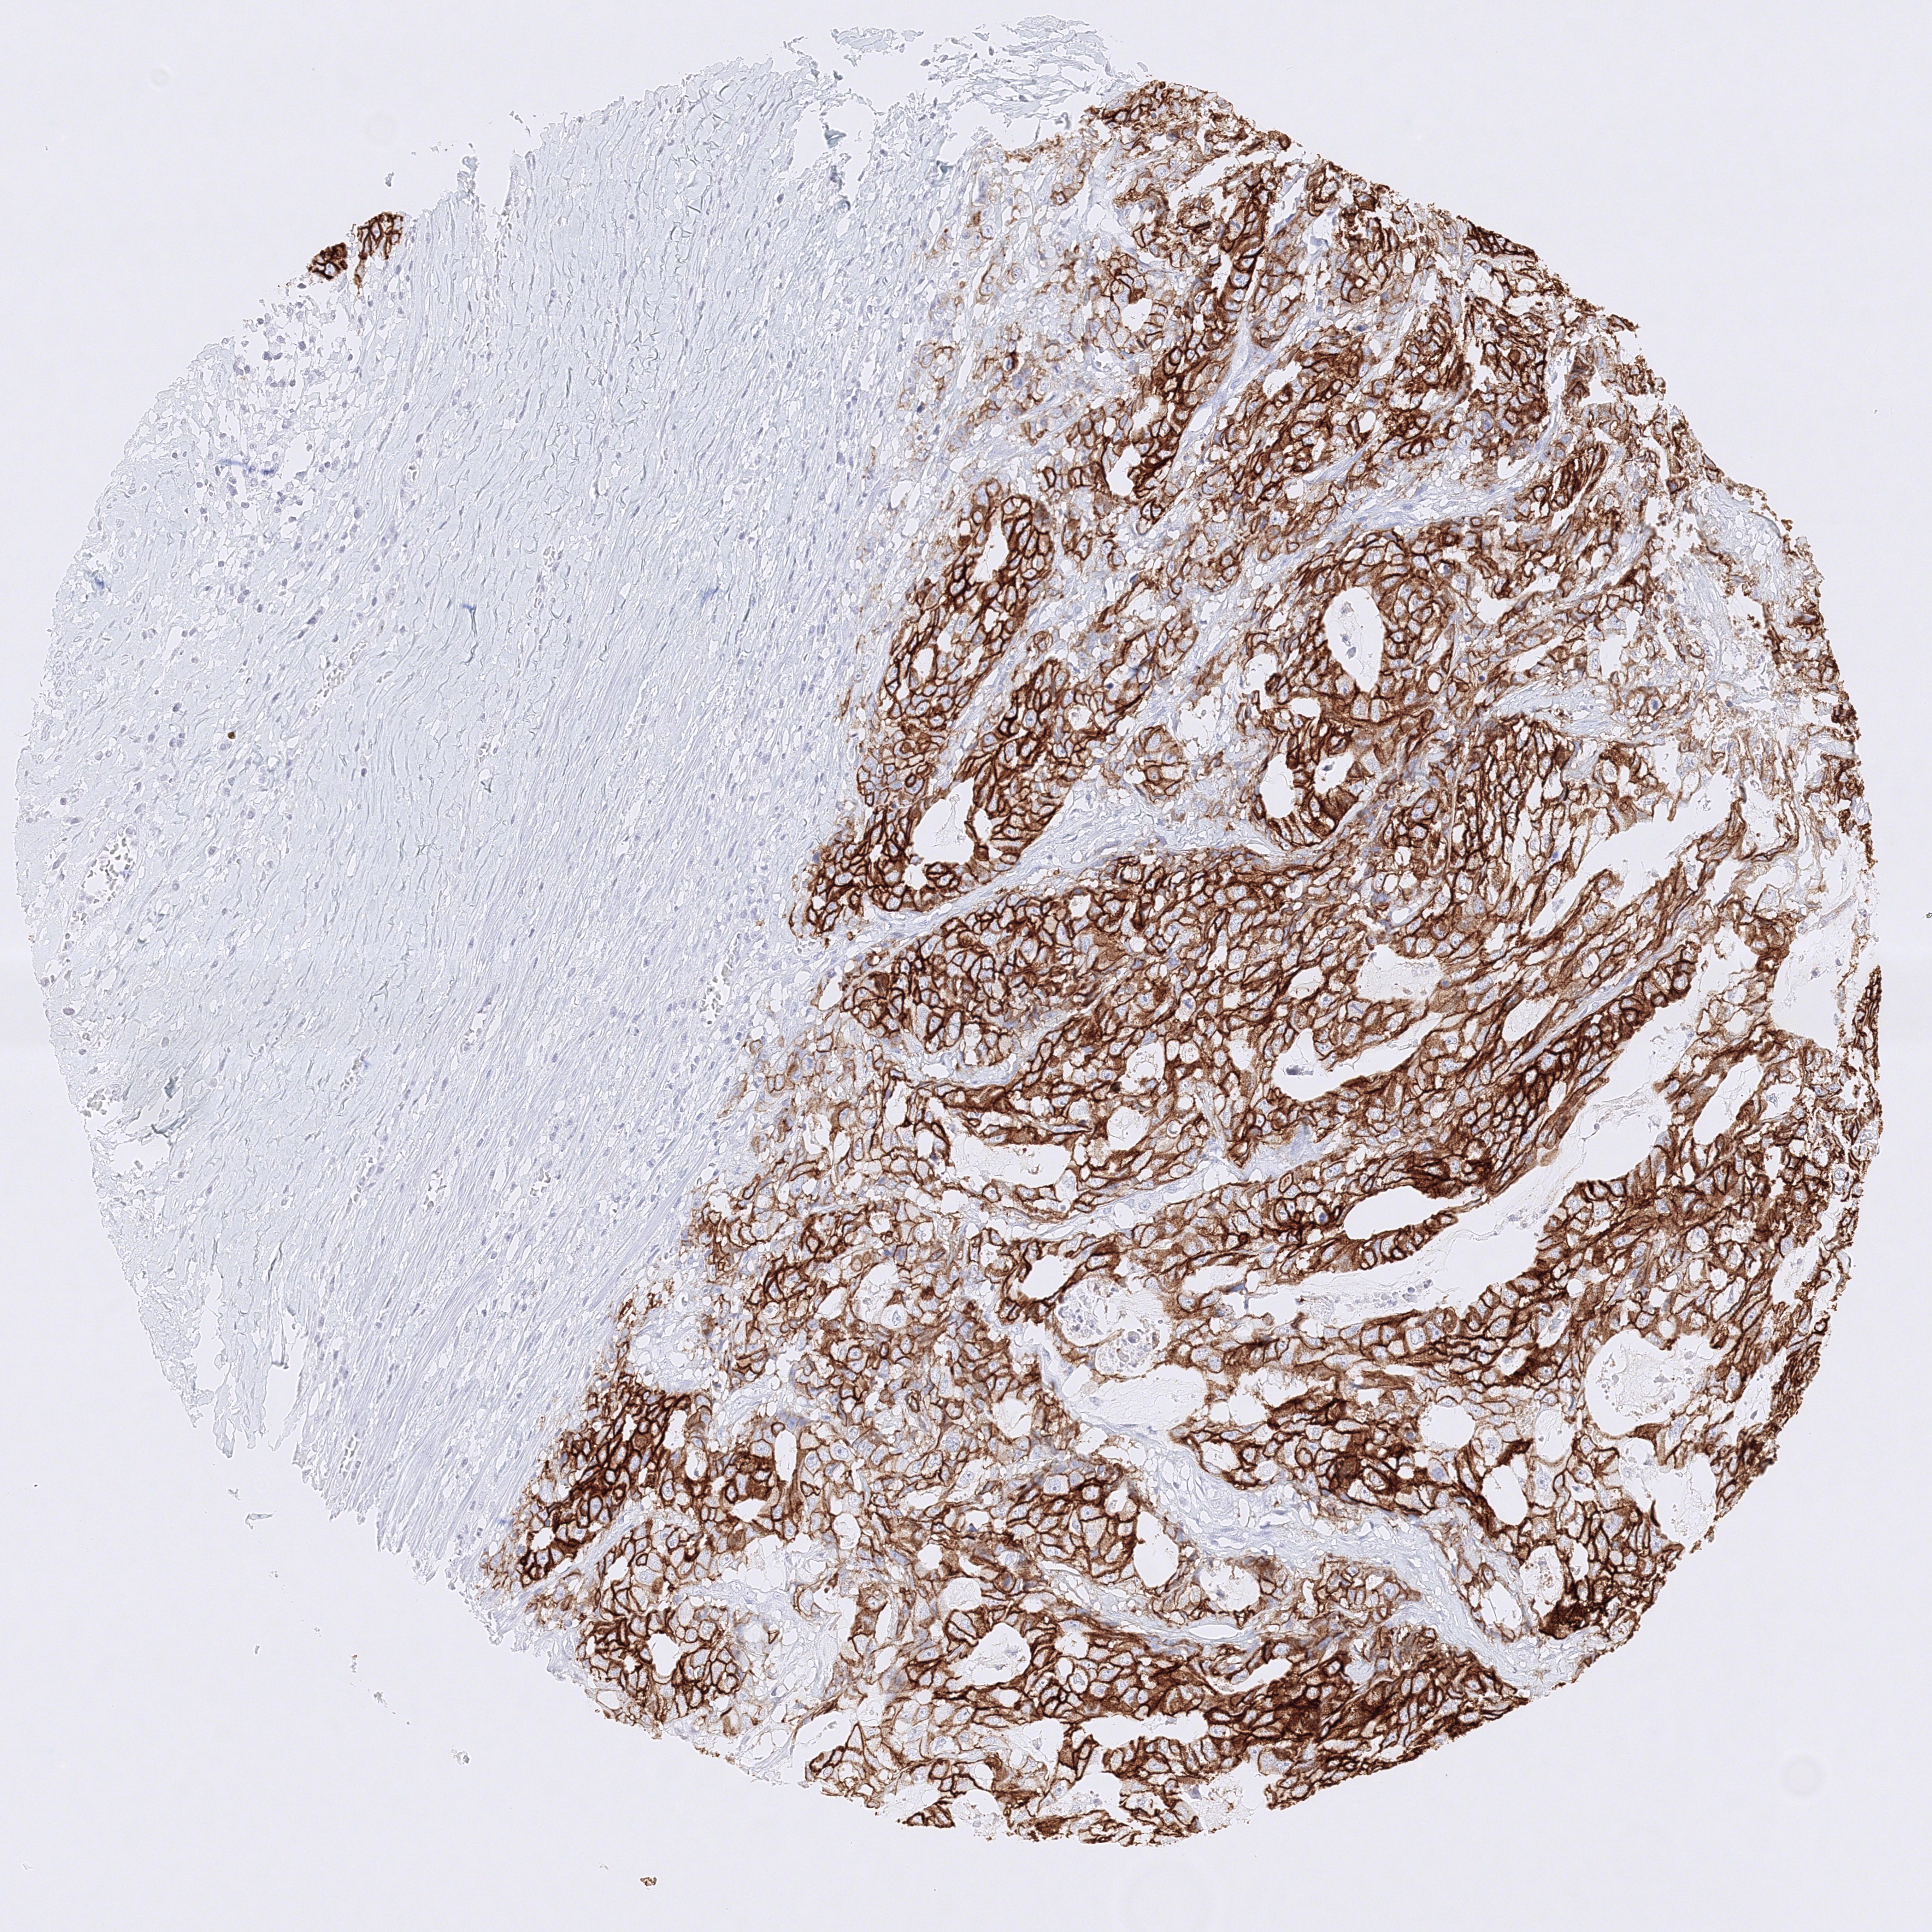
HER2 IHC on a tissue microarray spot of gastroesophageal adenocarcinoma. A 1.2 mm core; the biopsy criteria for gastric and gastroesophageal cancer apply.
IHC score: 3+
Interpretation: positive